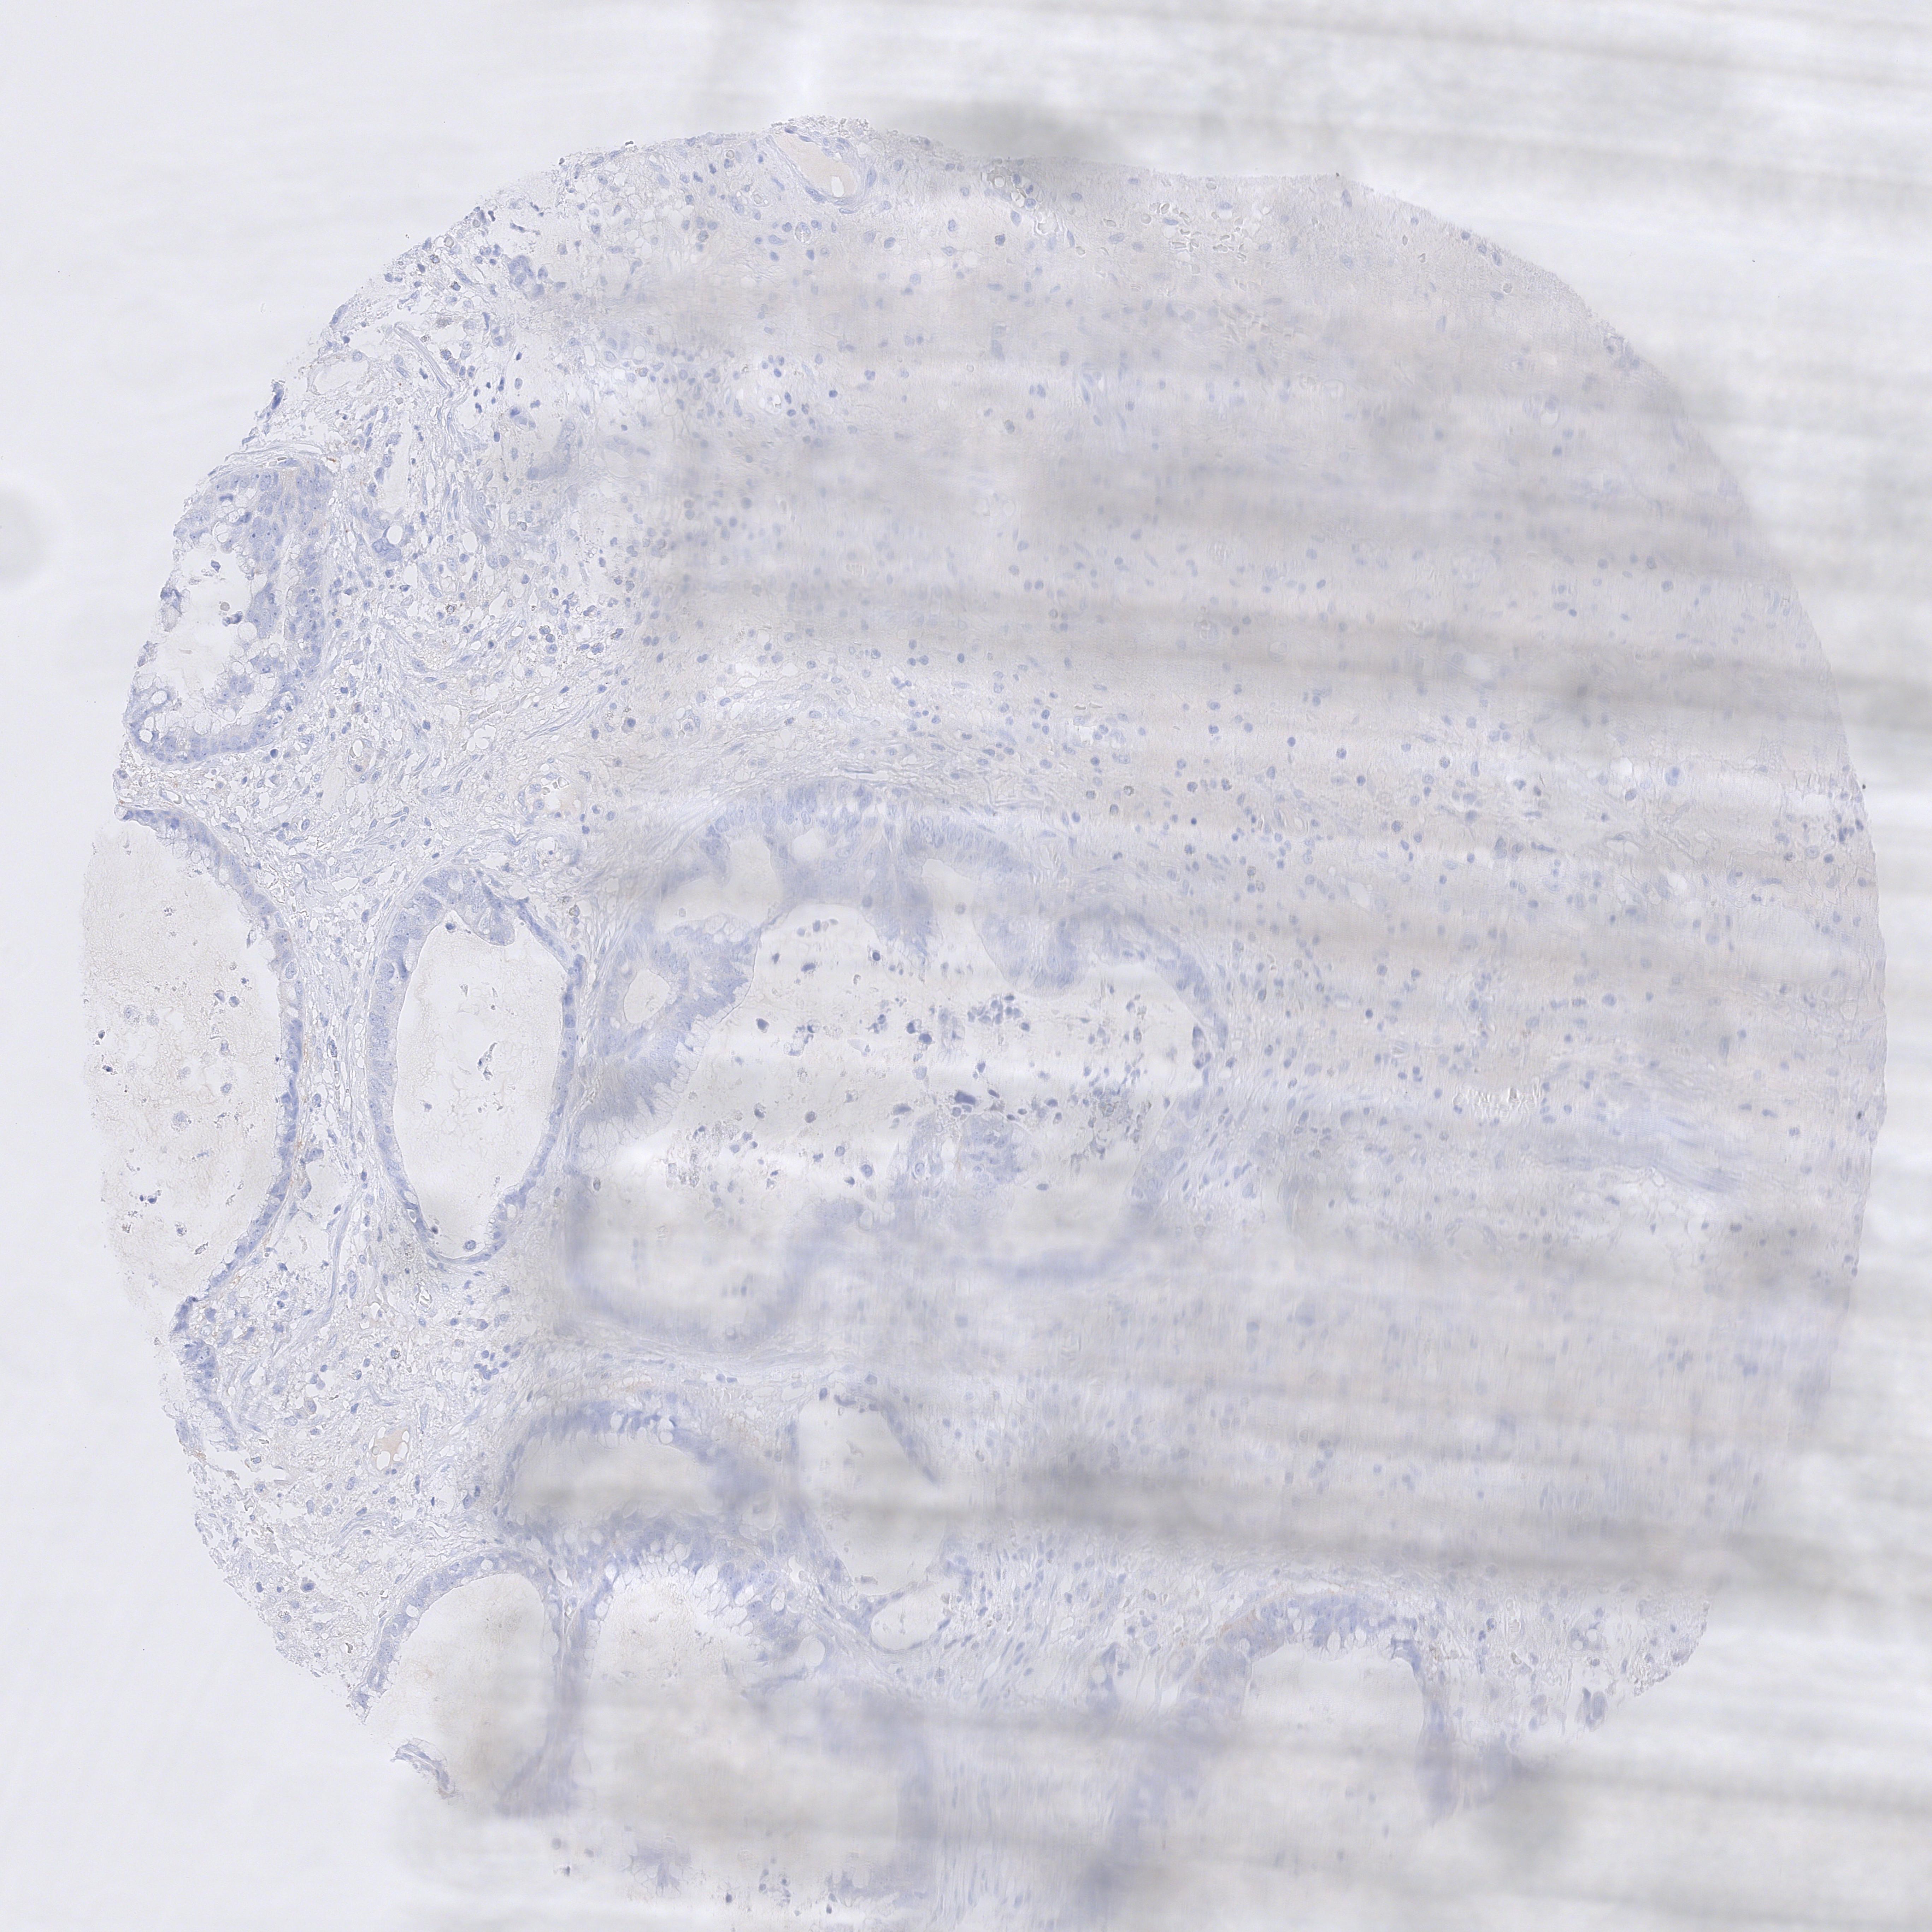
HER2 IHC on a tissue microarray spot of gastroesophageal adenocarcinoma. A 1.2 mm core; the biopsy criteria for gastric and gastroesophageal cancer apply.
The core is HER2-negative.